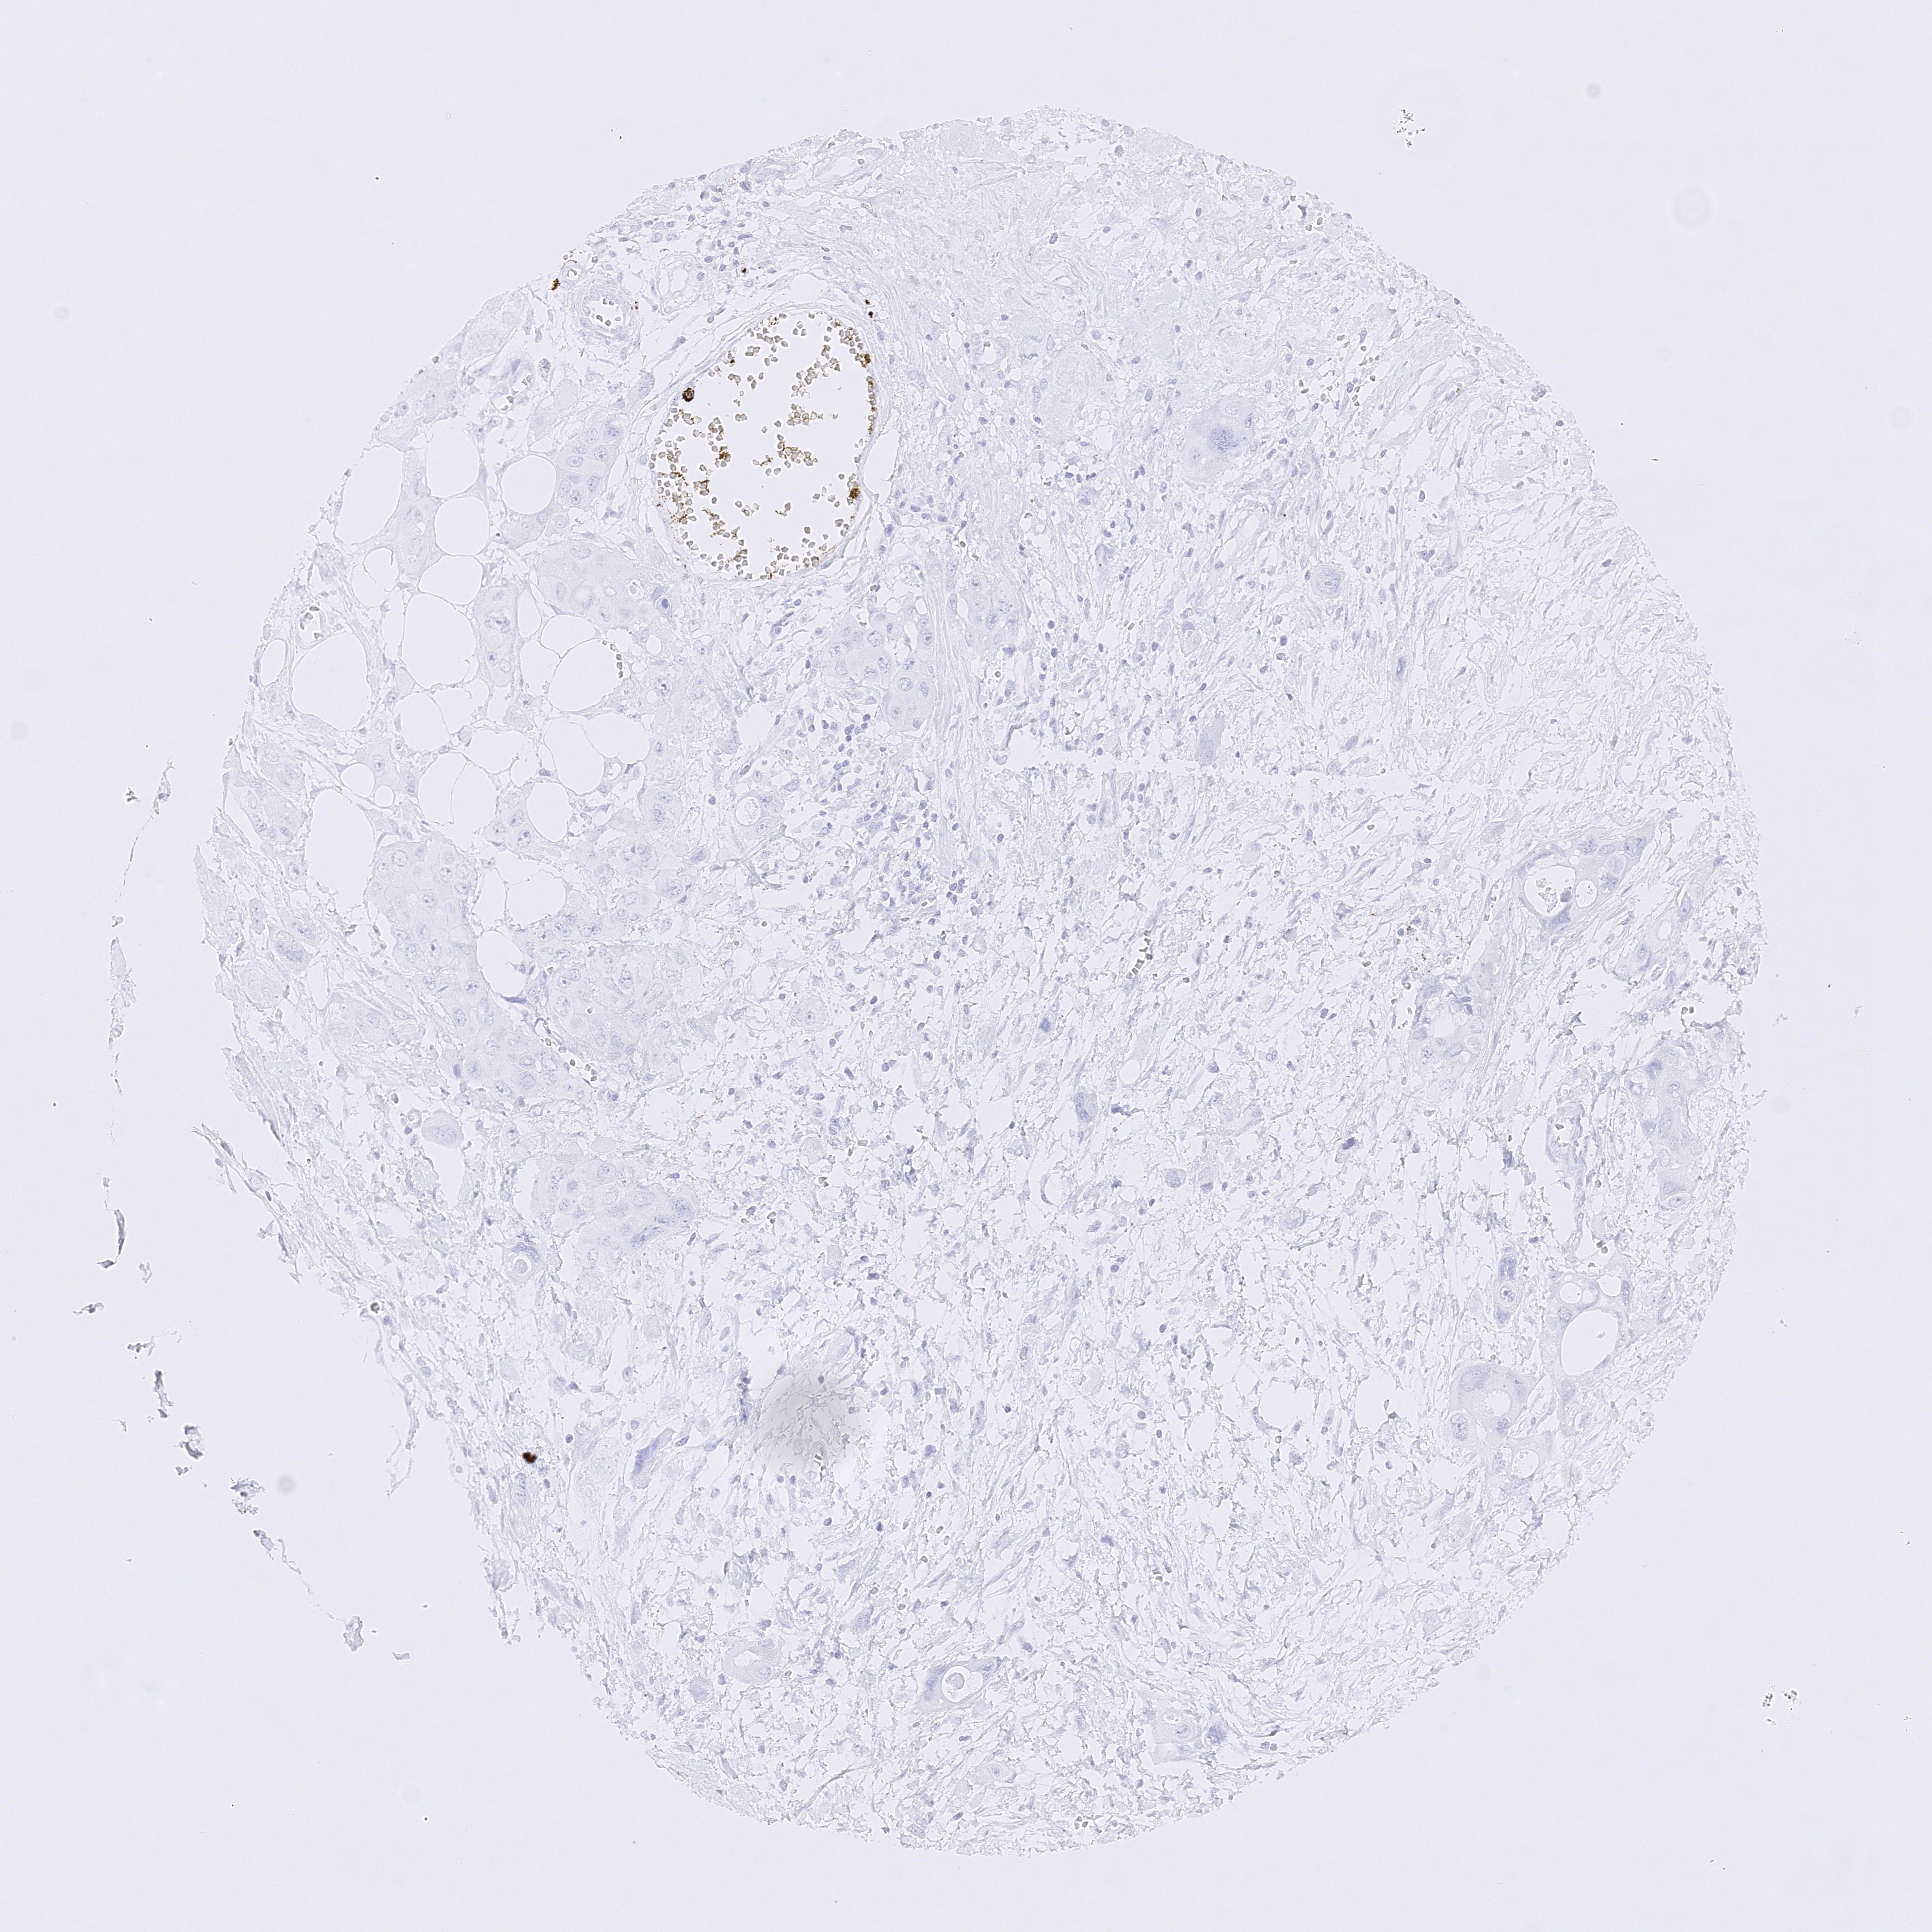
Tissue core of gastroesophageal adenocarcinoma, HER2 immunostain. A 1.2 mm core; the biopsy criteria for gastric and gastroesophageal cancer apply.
Negative for HER2 by immunohistochemistry (score 0).